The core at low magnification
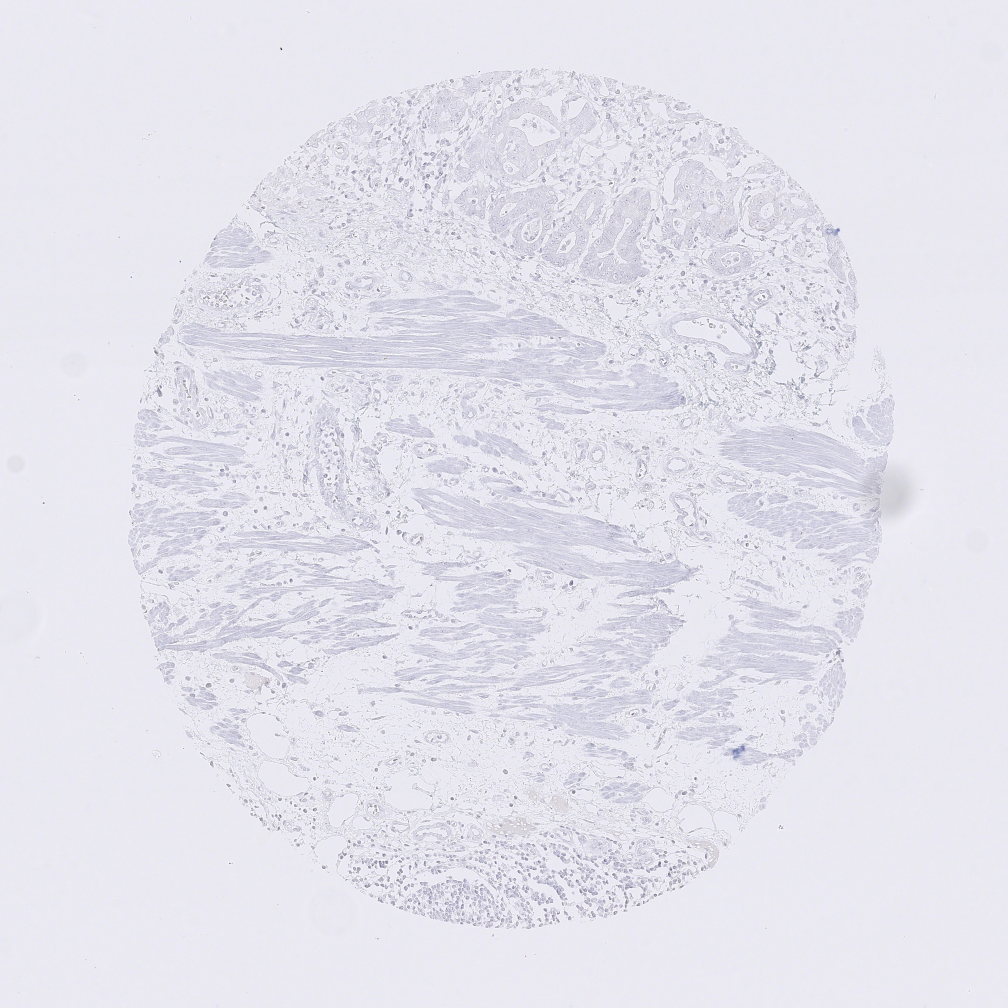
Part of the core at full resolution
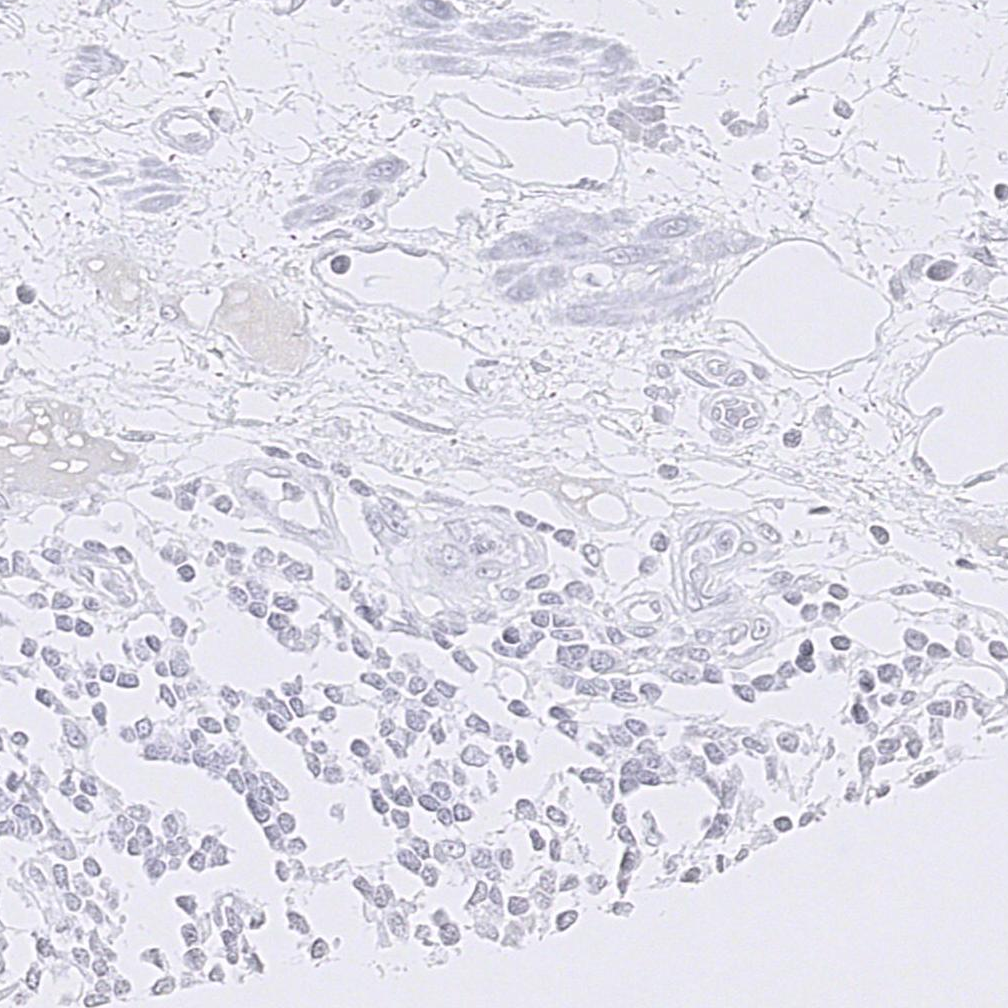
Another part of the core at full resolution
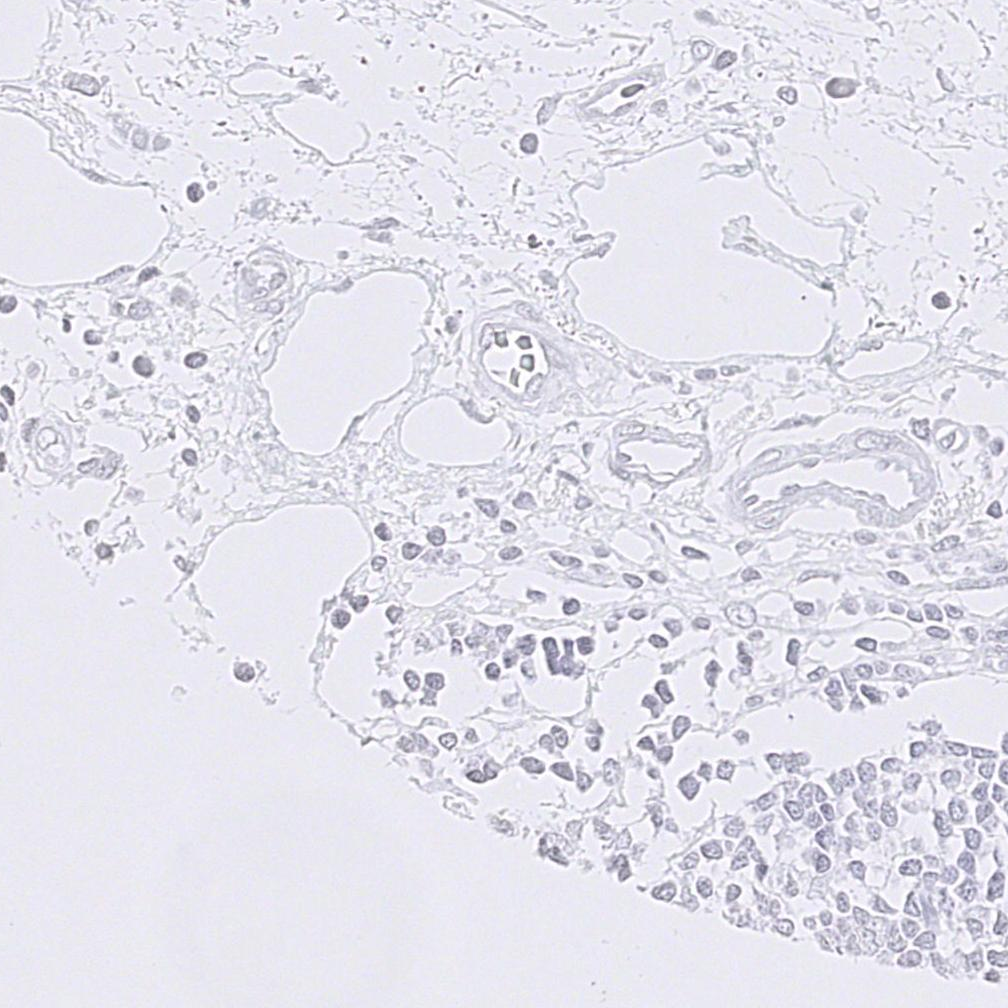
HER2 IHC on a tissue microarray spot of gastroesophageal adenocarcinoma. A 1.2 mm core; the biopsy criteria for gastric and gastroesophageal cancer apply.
IHC score 0, defined as no membrane staining, or staining in fewer than 5 tumor cells. The result is negative.